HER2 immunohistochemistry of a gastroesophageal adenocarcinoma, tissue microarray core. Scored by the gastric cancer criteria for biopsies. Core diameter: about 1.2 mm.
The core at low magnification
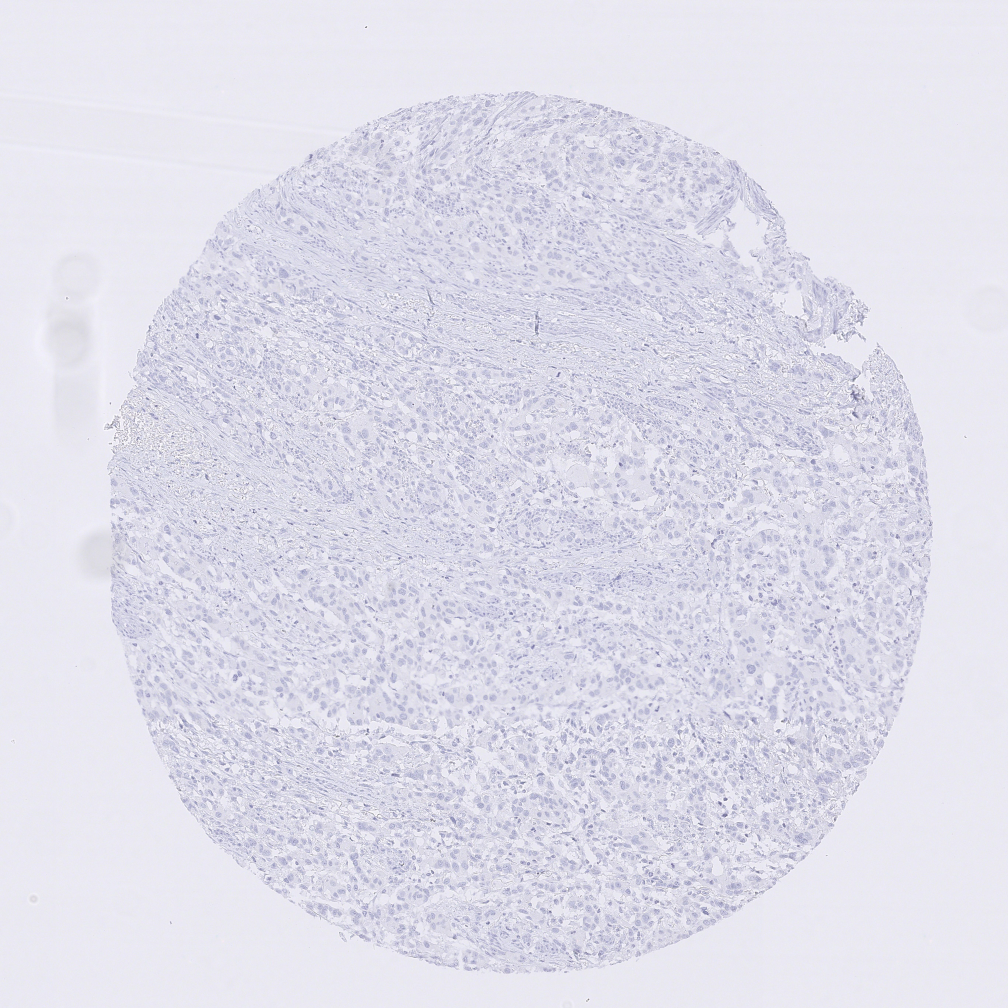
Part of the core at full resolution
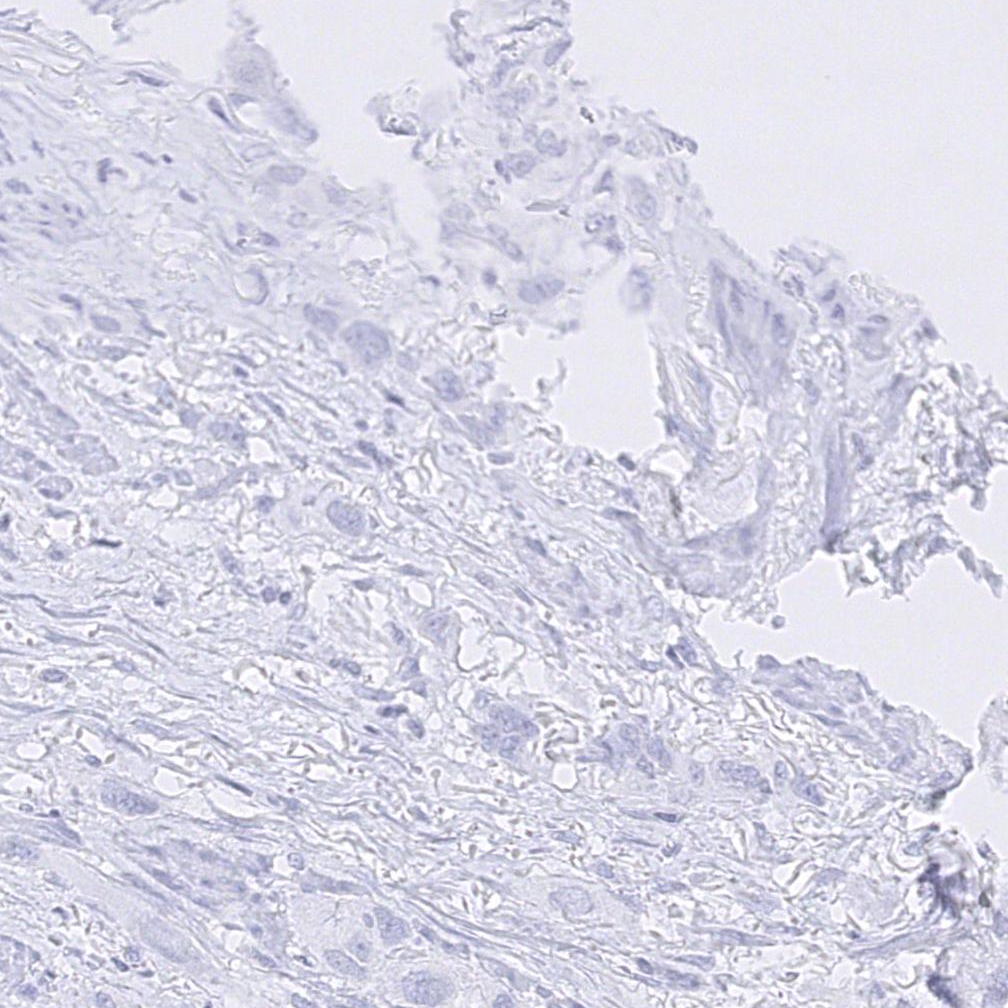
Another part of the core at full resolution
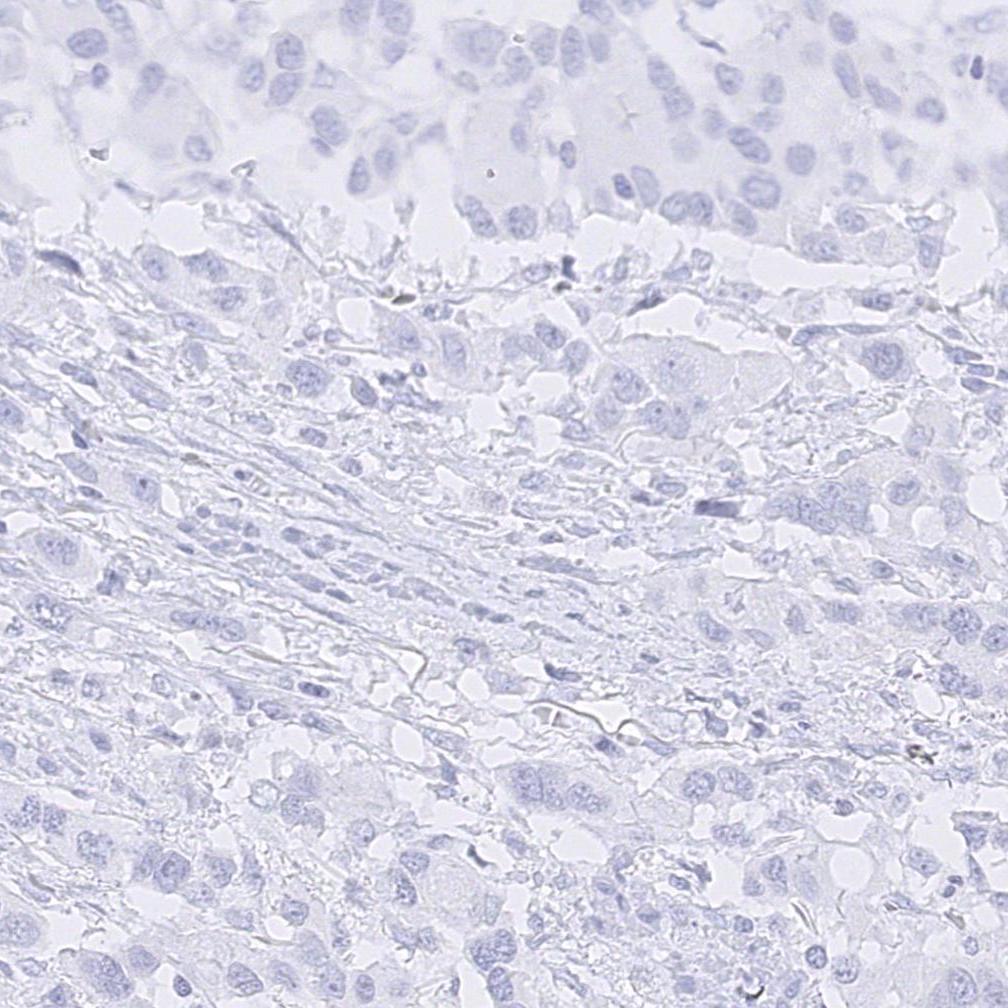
IHC score: 0
Interpretation: negative